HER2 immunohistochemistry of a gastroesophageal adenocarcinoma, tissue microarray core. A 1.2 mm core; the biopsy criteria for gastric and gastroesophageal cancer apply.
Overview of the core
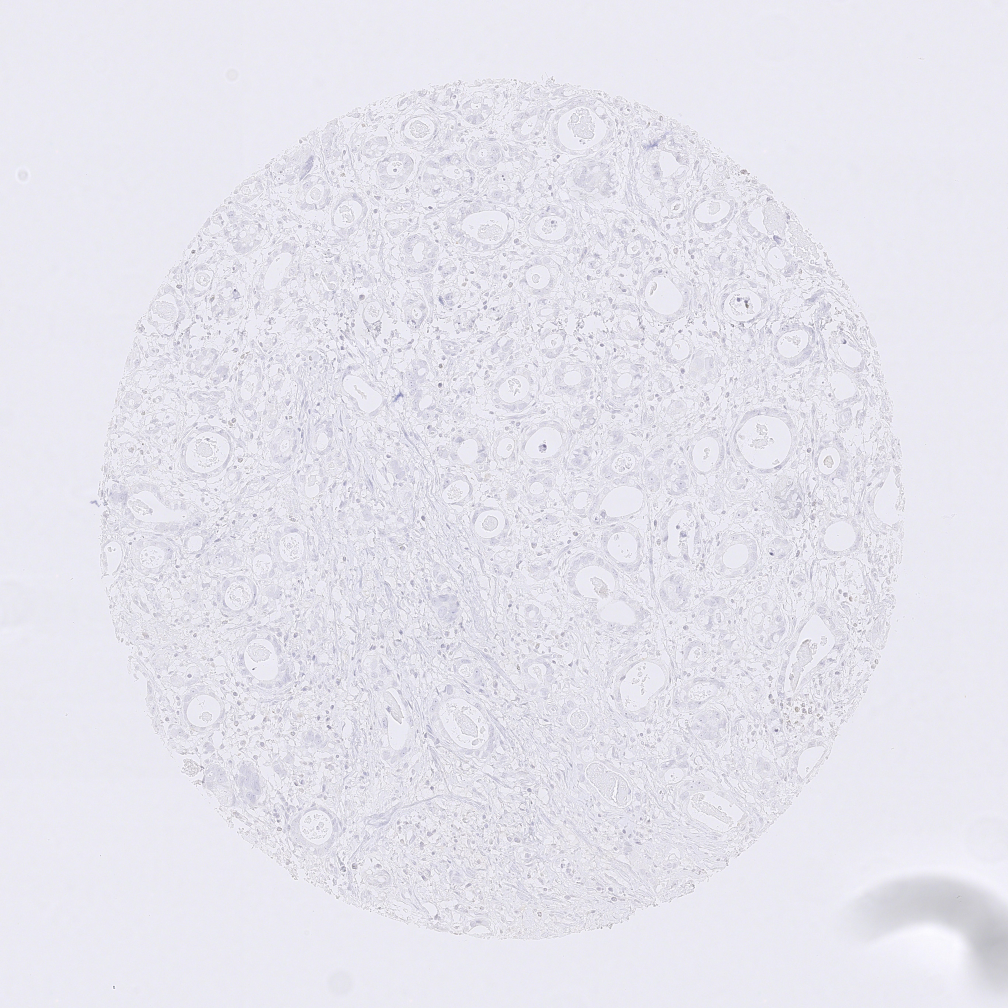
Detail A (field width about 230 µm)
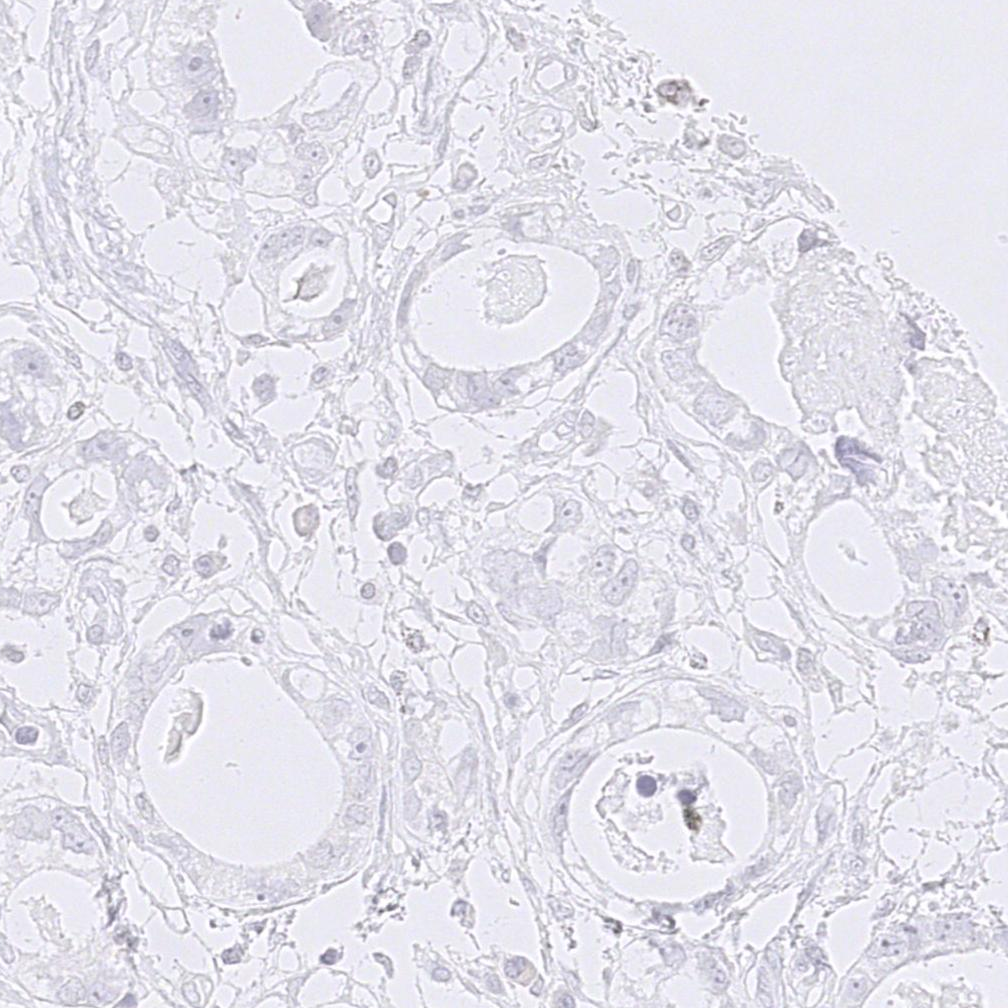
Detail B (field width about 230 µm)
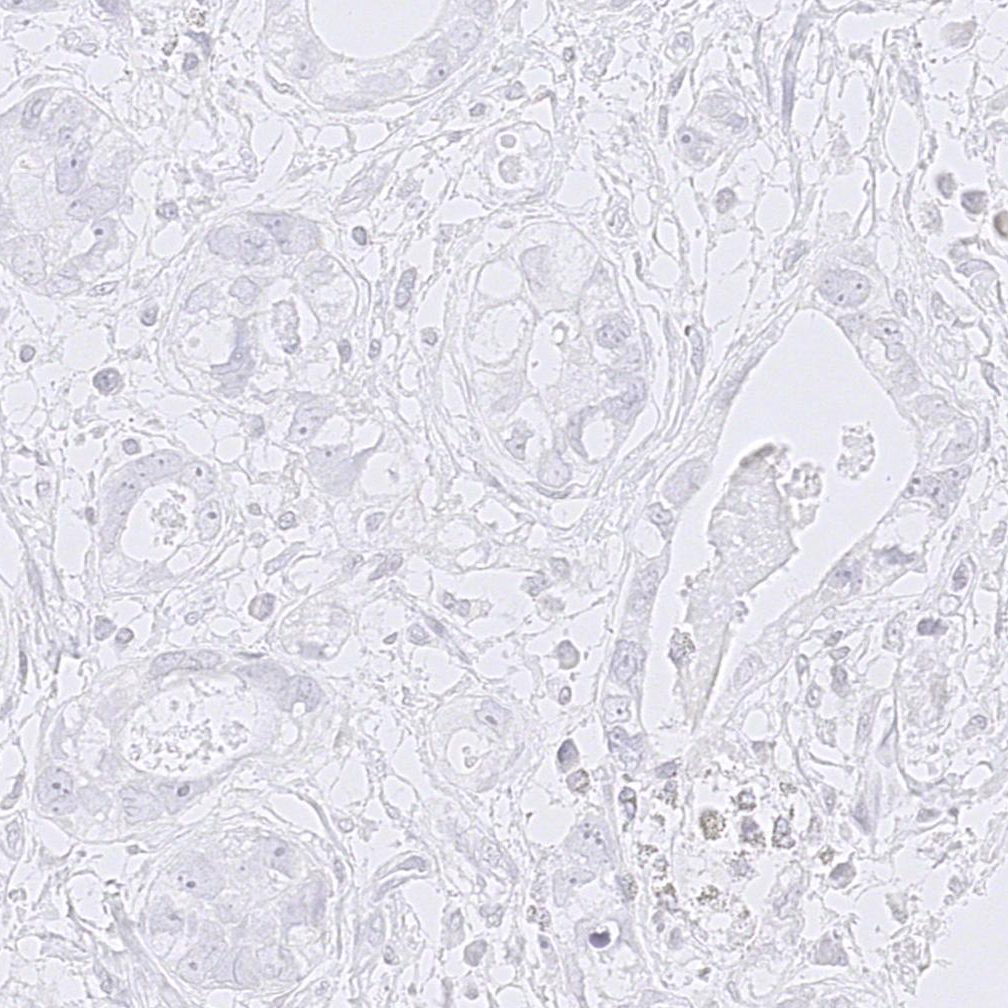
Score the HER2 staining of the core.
Negative for HER2 by immunohistochemistry (score 0).